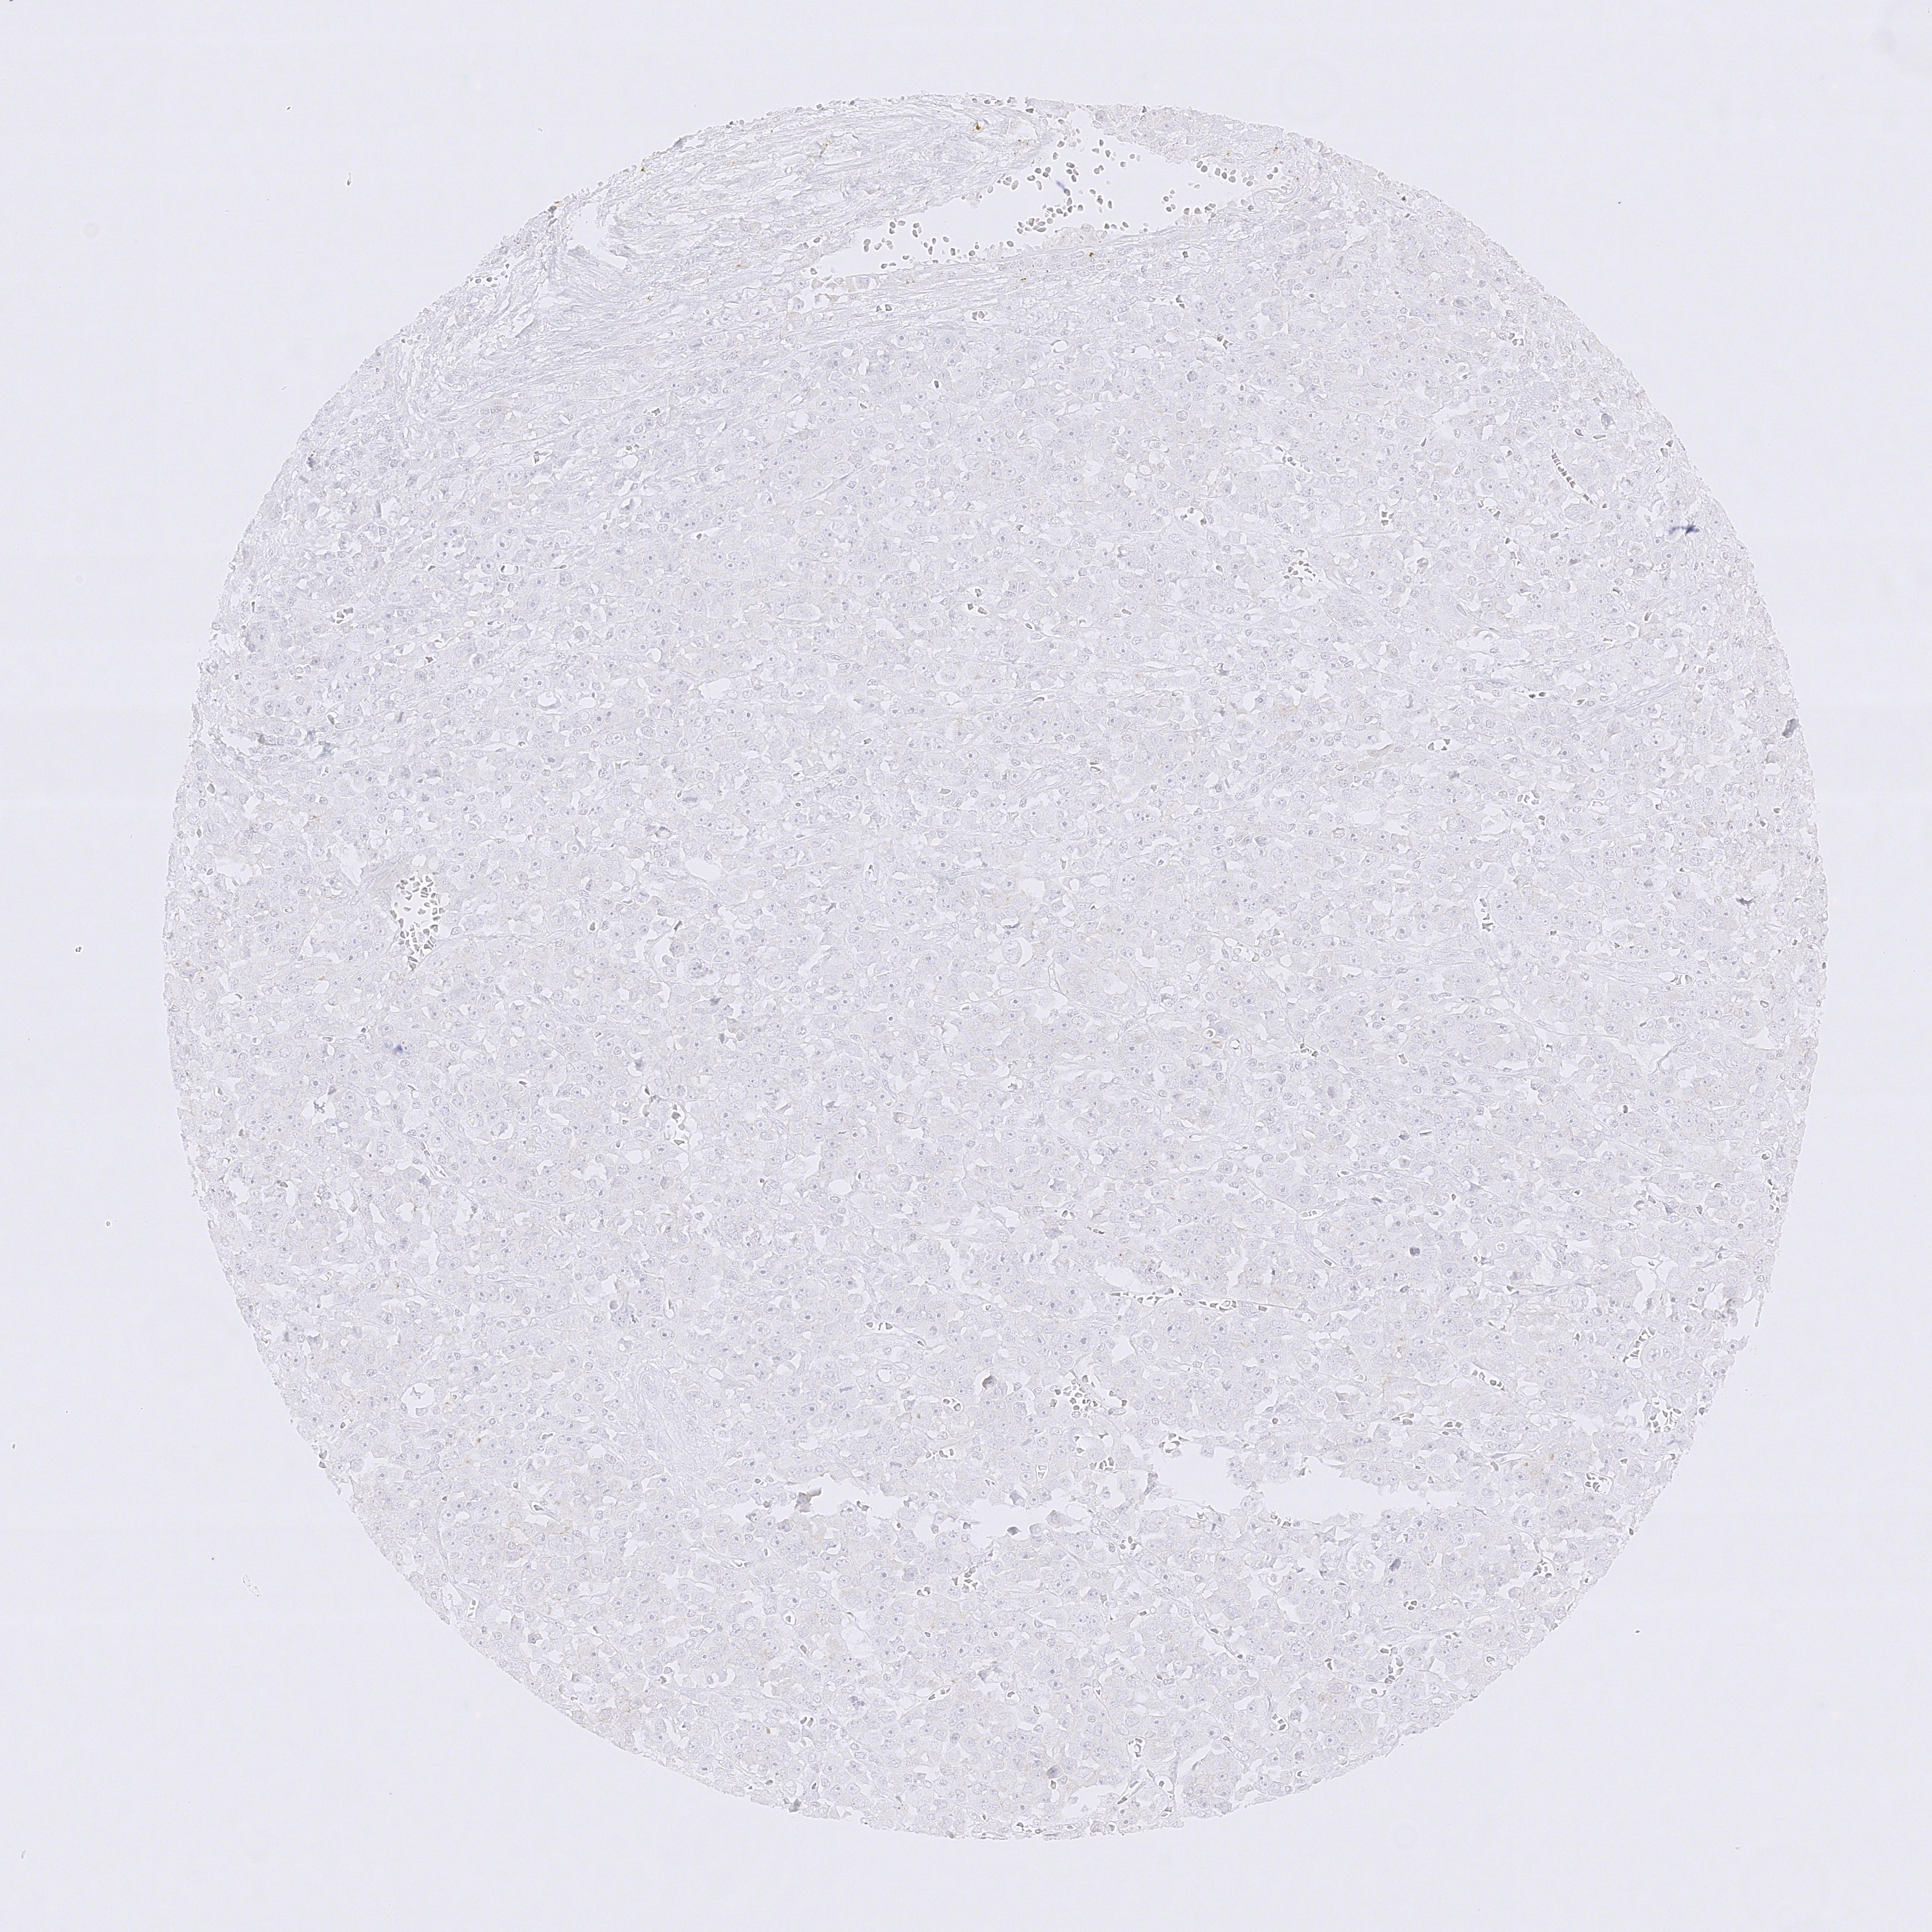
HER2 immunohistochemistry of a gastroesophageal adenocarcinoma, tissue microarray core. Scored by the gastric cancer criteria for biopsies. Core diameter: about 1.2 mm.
IHC score: 0
Interpretation: negative